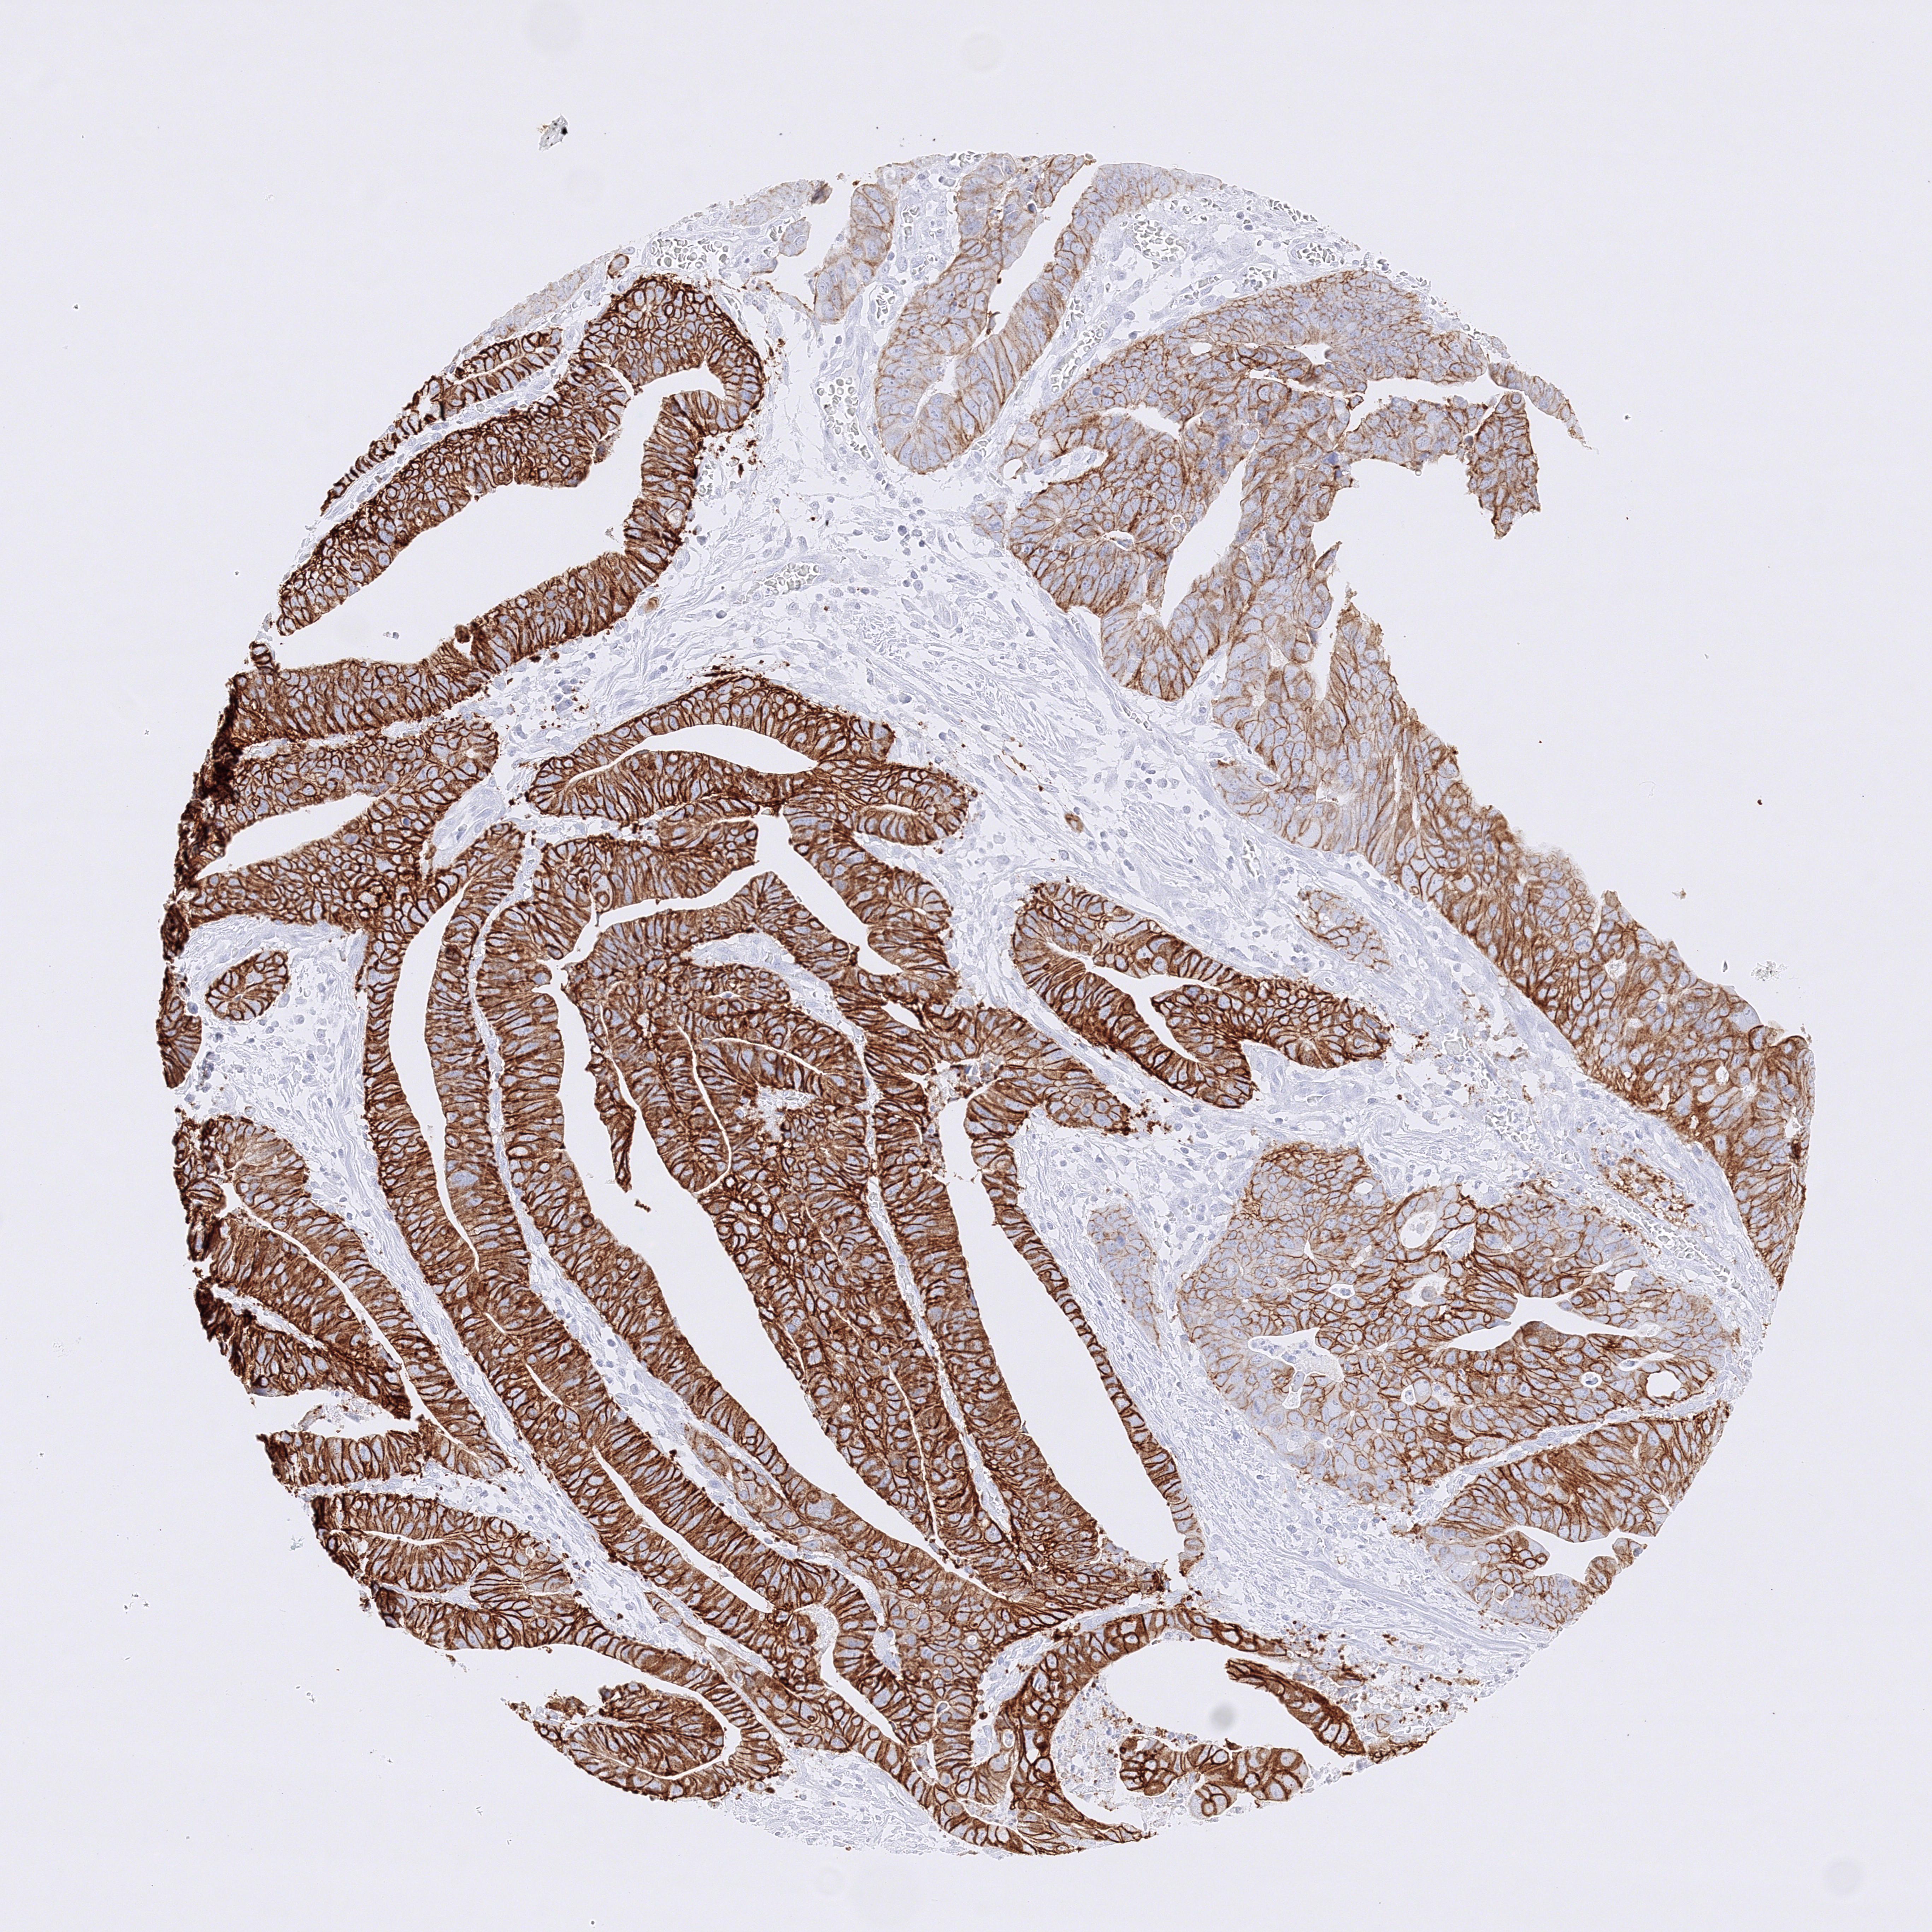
HER2 immunohistochemistry of a gastroesophageal adenocarcinoma, tissue microarray core.
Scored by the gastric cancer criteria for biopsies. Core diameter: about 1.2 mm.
Positive for HER2 by immunohistochemistry (score 3+).